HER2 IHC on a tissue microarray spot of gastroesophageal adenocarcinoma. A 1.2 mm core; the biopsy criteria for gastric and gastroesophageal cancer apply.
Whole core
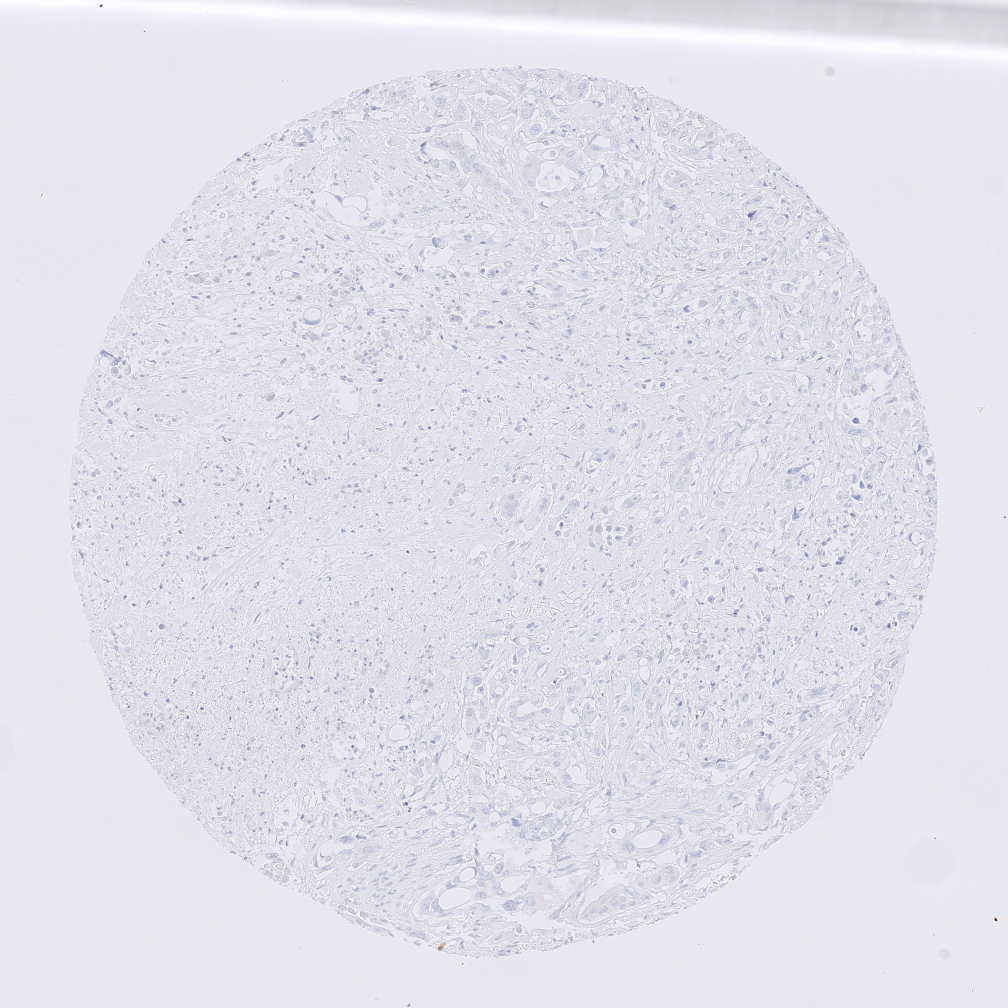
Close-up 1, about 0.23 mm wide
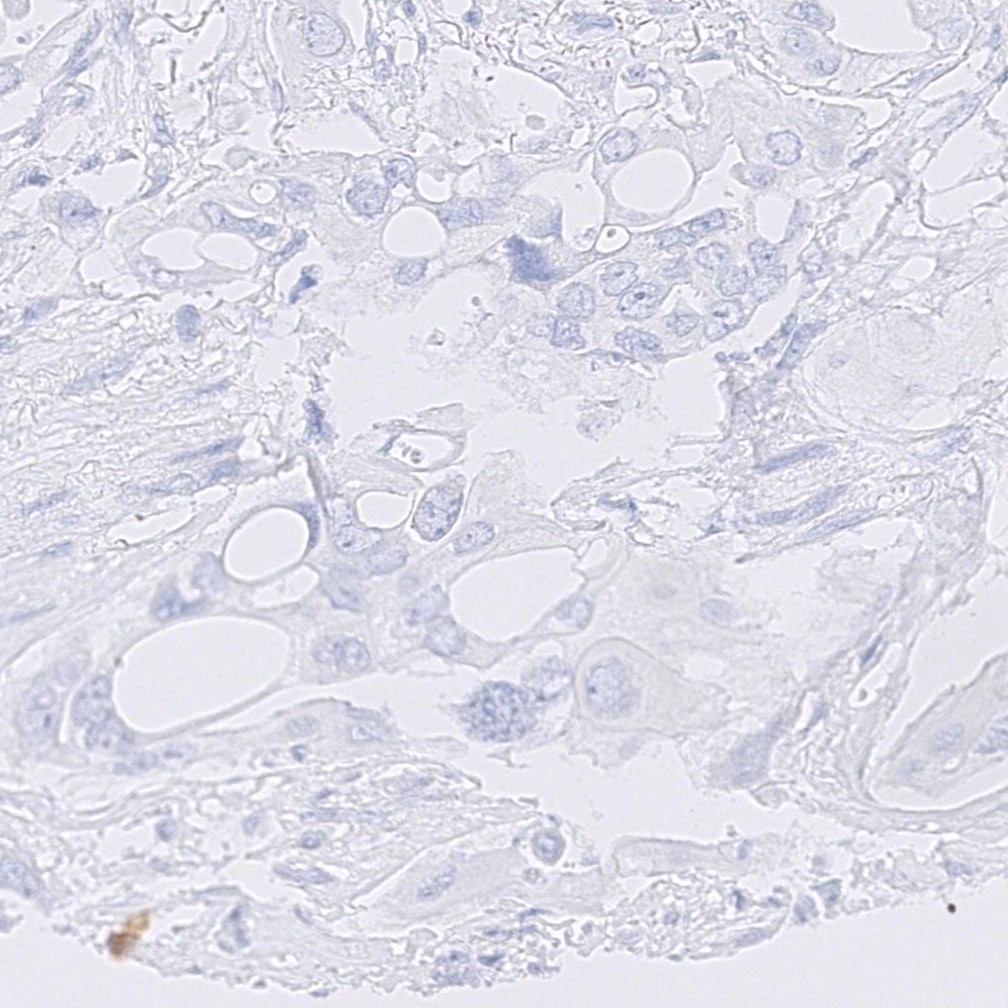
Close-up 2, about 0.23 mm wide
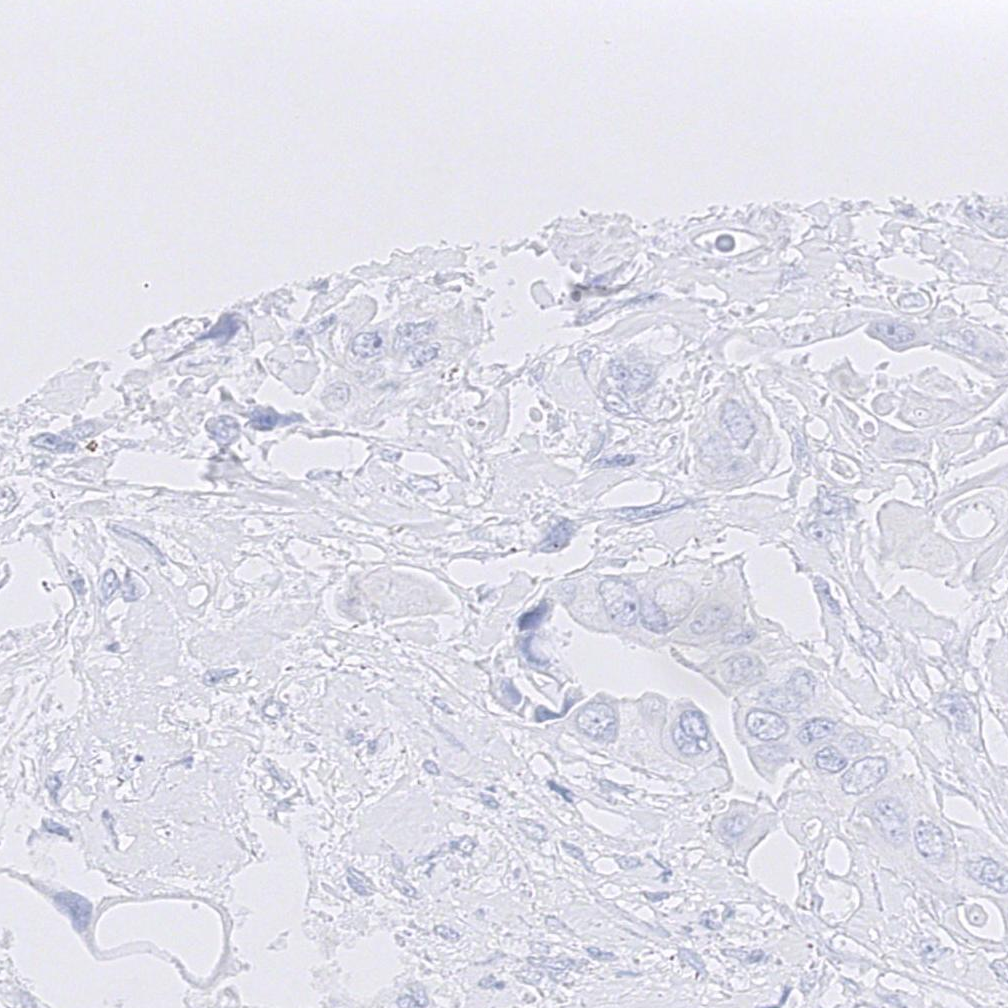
HER2 score: 0
Interpretation: negative